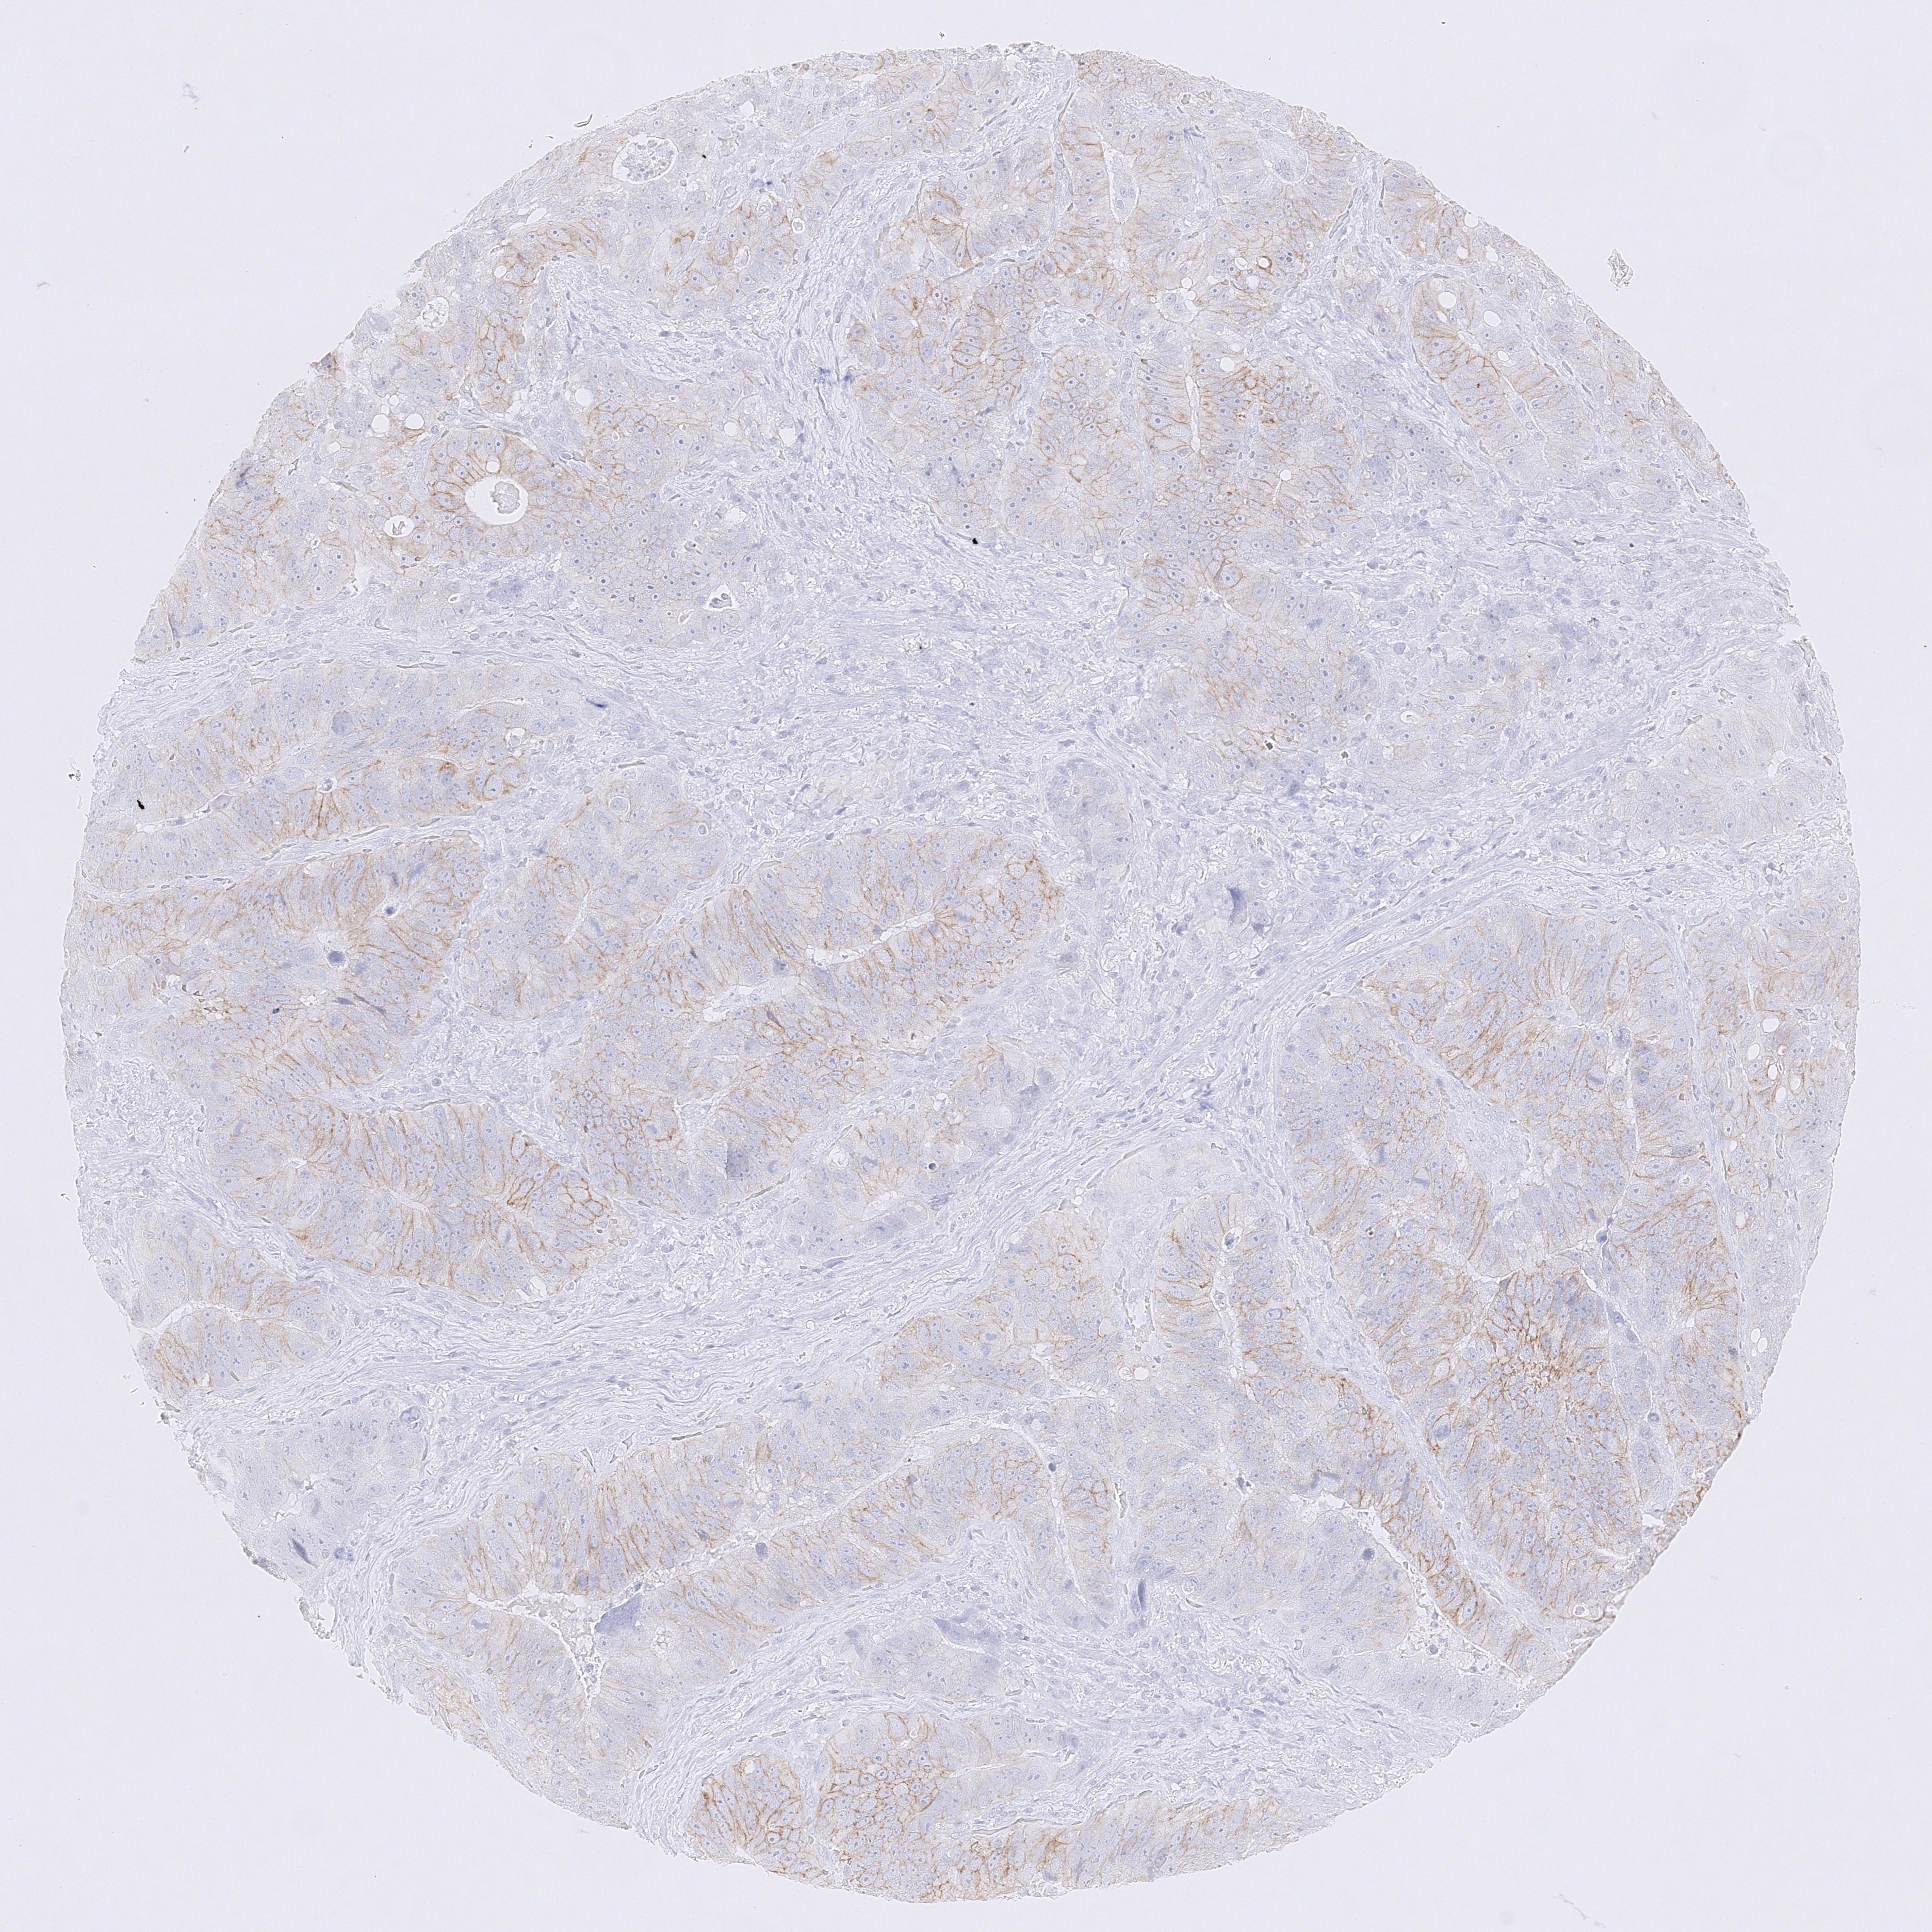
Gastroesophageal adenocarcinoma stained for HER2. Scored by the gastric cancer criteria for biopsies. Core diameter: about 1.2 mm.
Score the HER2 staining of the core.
HER2 IHC score: 2+ (equivocal).
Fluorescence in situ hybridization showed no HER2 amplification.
The final HER2 status is negative.